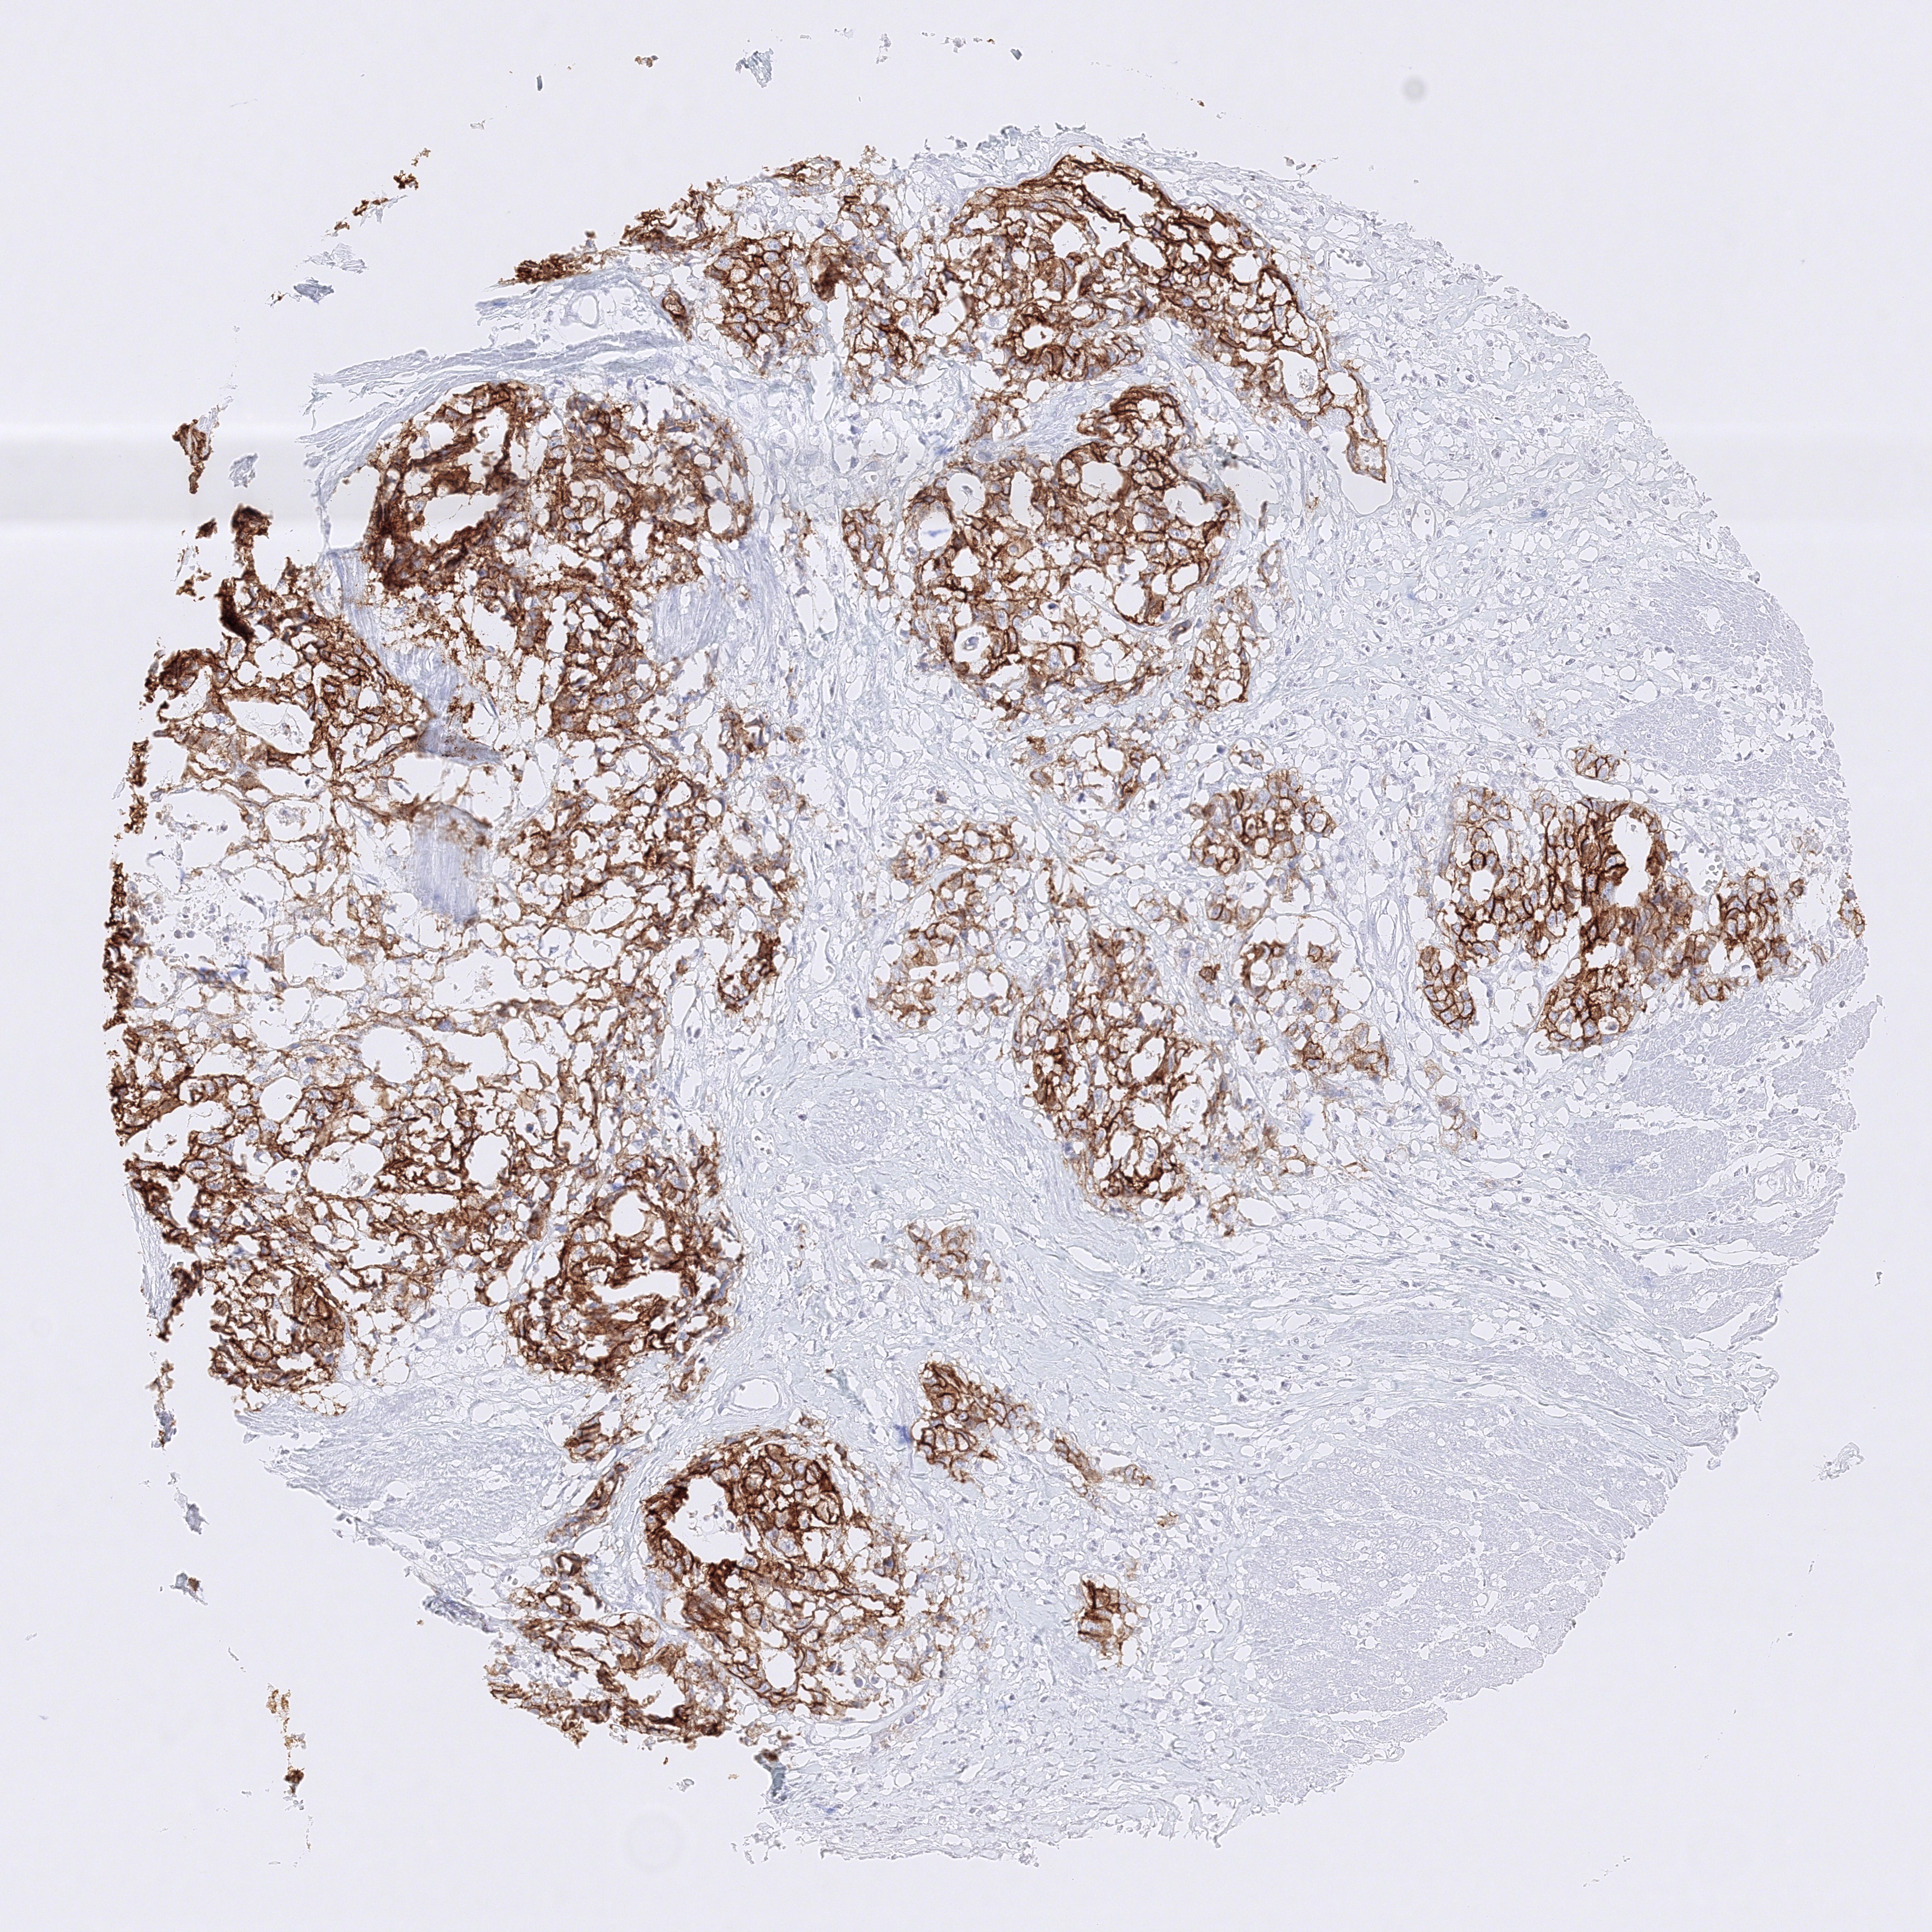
HER2 immunohistochemistry of a gastroesophageal adenocarcinoma, tissue microarray core.
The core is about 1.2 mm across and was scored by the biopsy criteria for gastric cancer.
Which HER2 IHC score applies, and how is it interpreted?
HER2 IHC score: 3+ (positive).